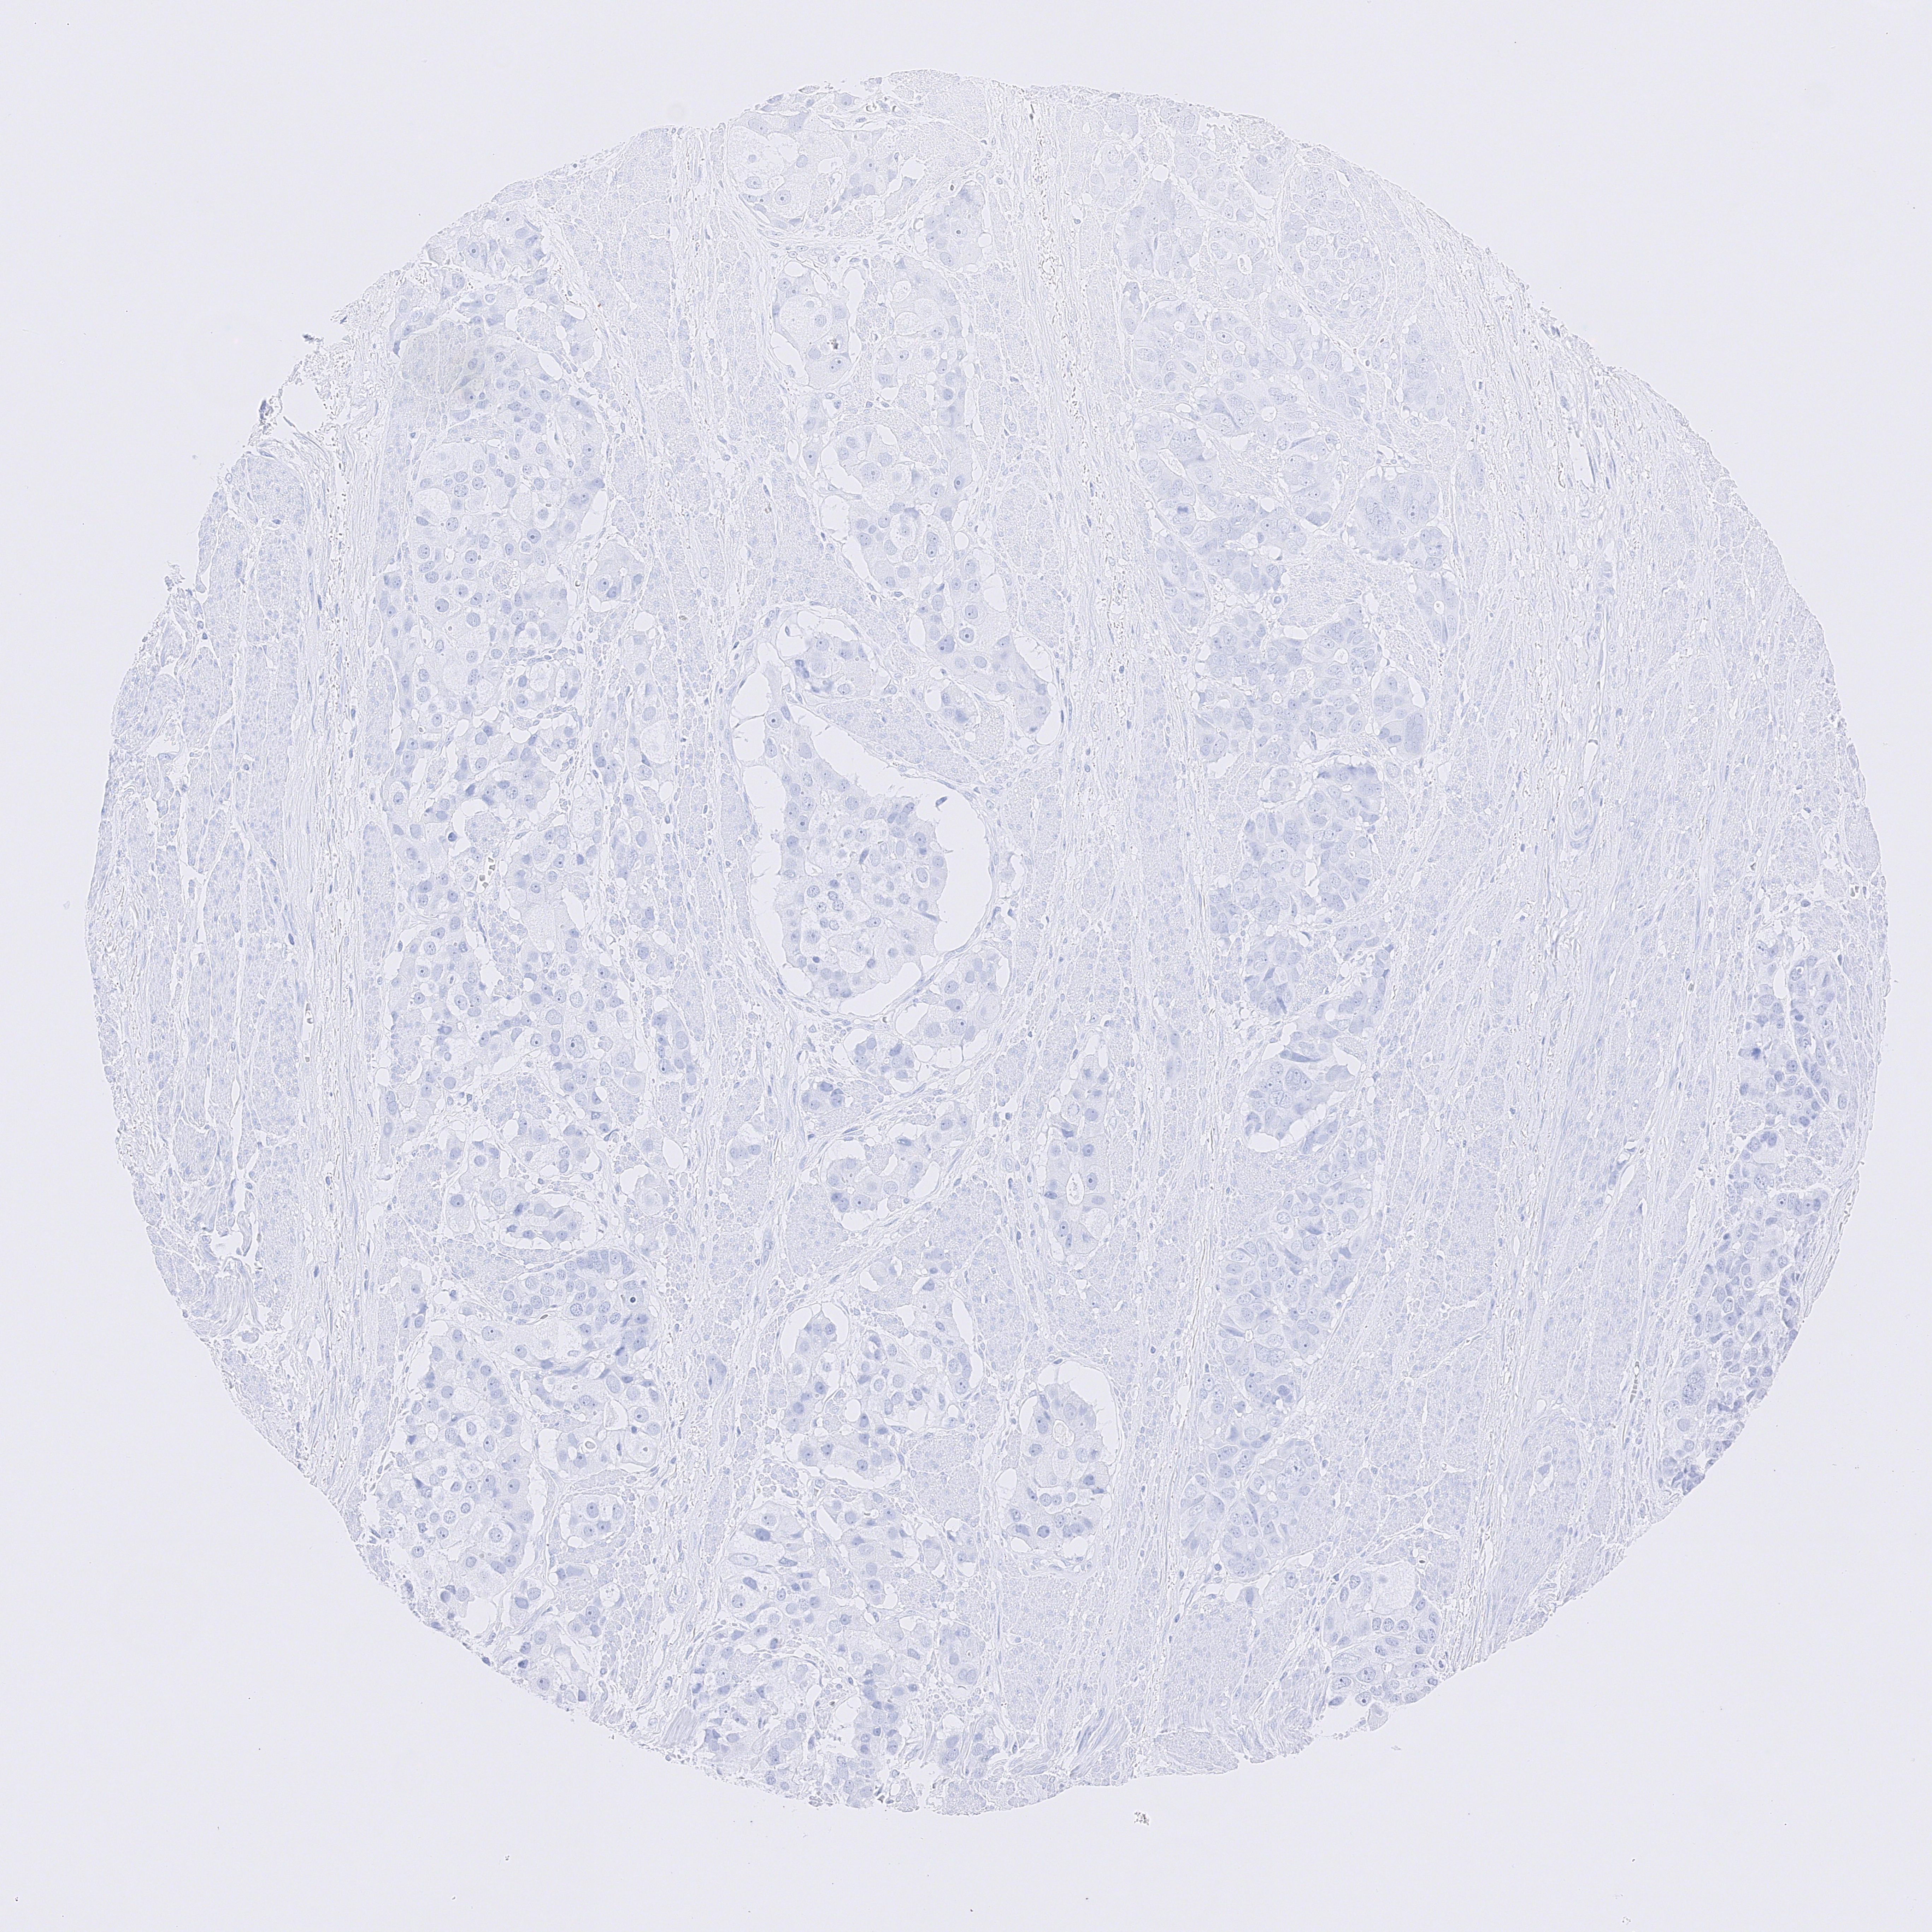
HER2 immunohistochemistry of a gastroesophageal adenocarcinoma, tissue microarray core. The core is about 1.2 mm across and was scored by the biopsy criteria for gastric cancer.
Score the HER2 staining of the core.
HER2 IHC score 0, defined as no group of 5 or more tumor cells with membrane staining. The result is negative.